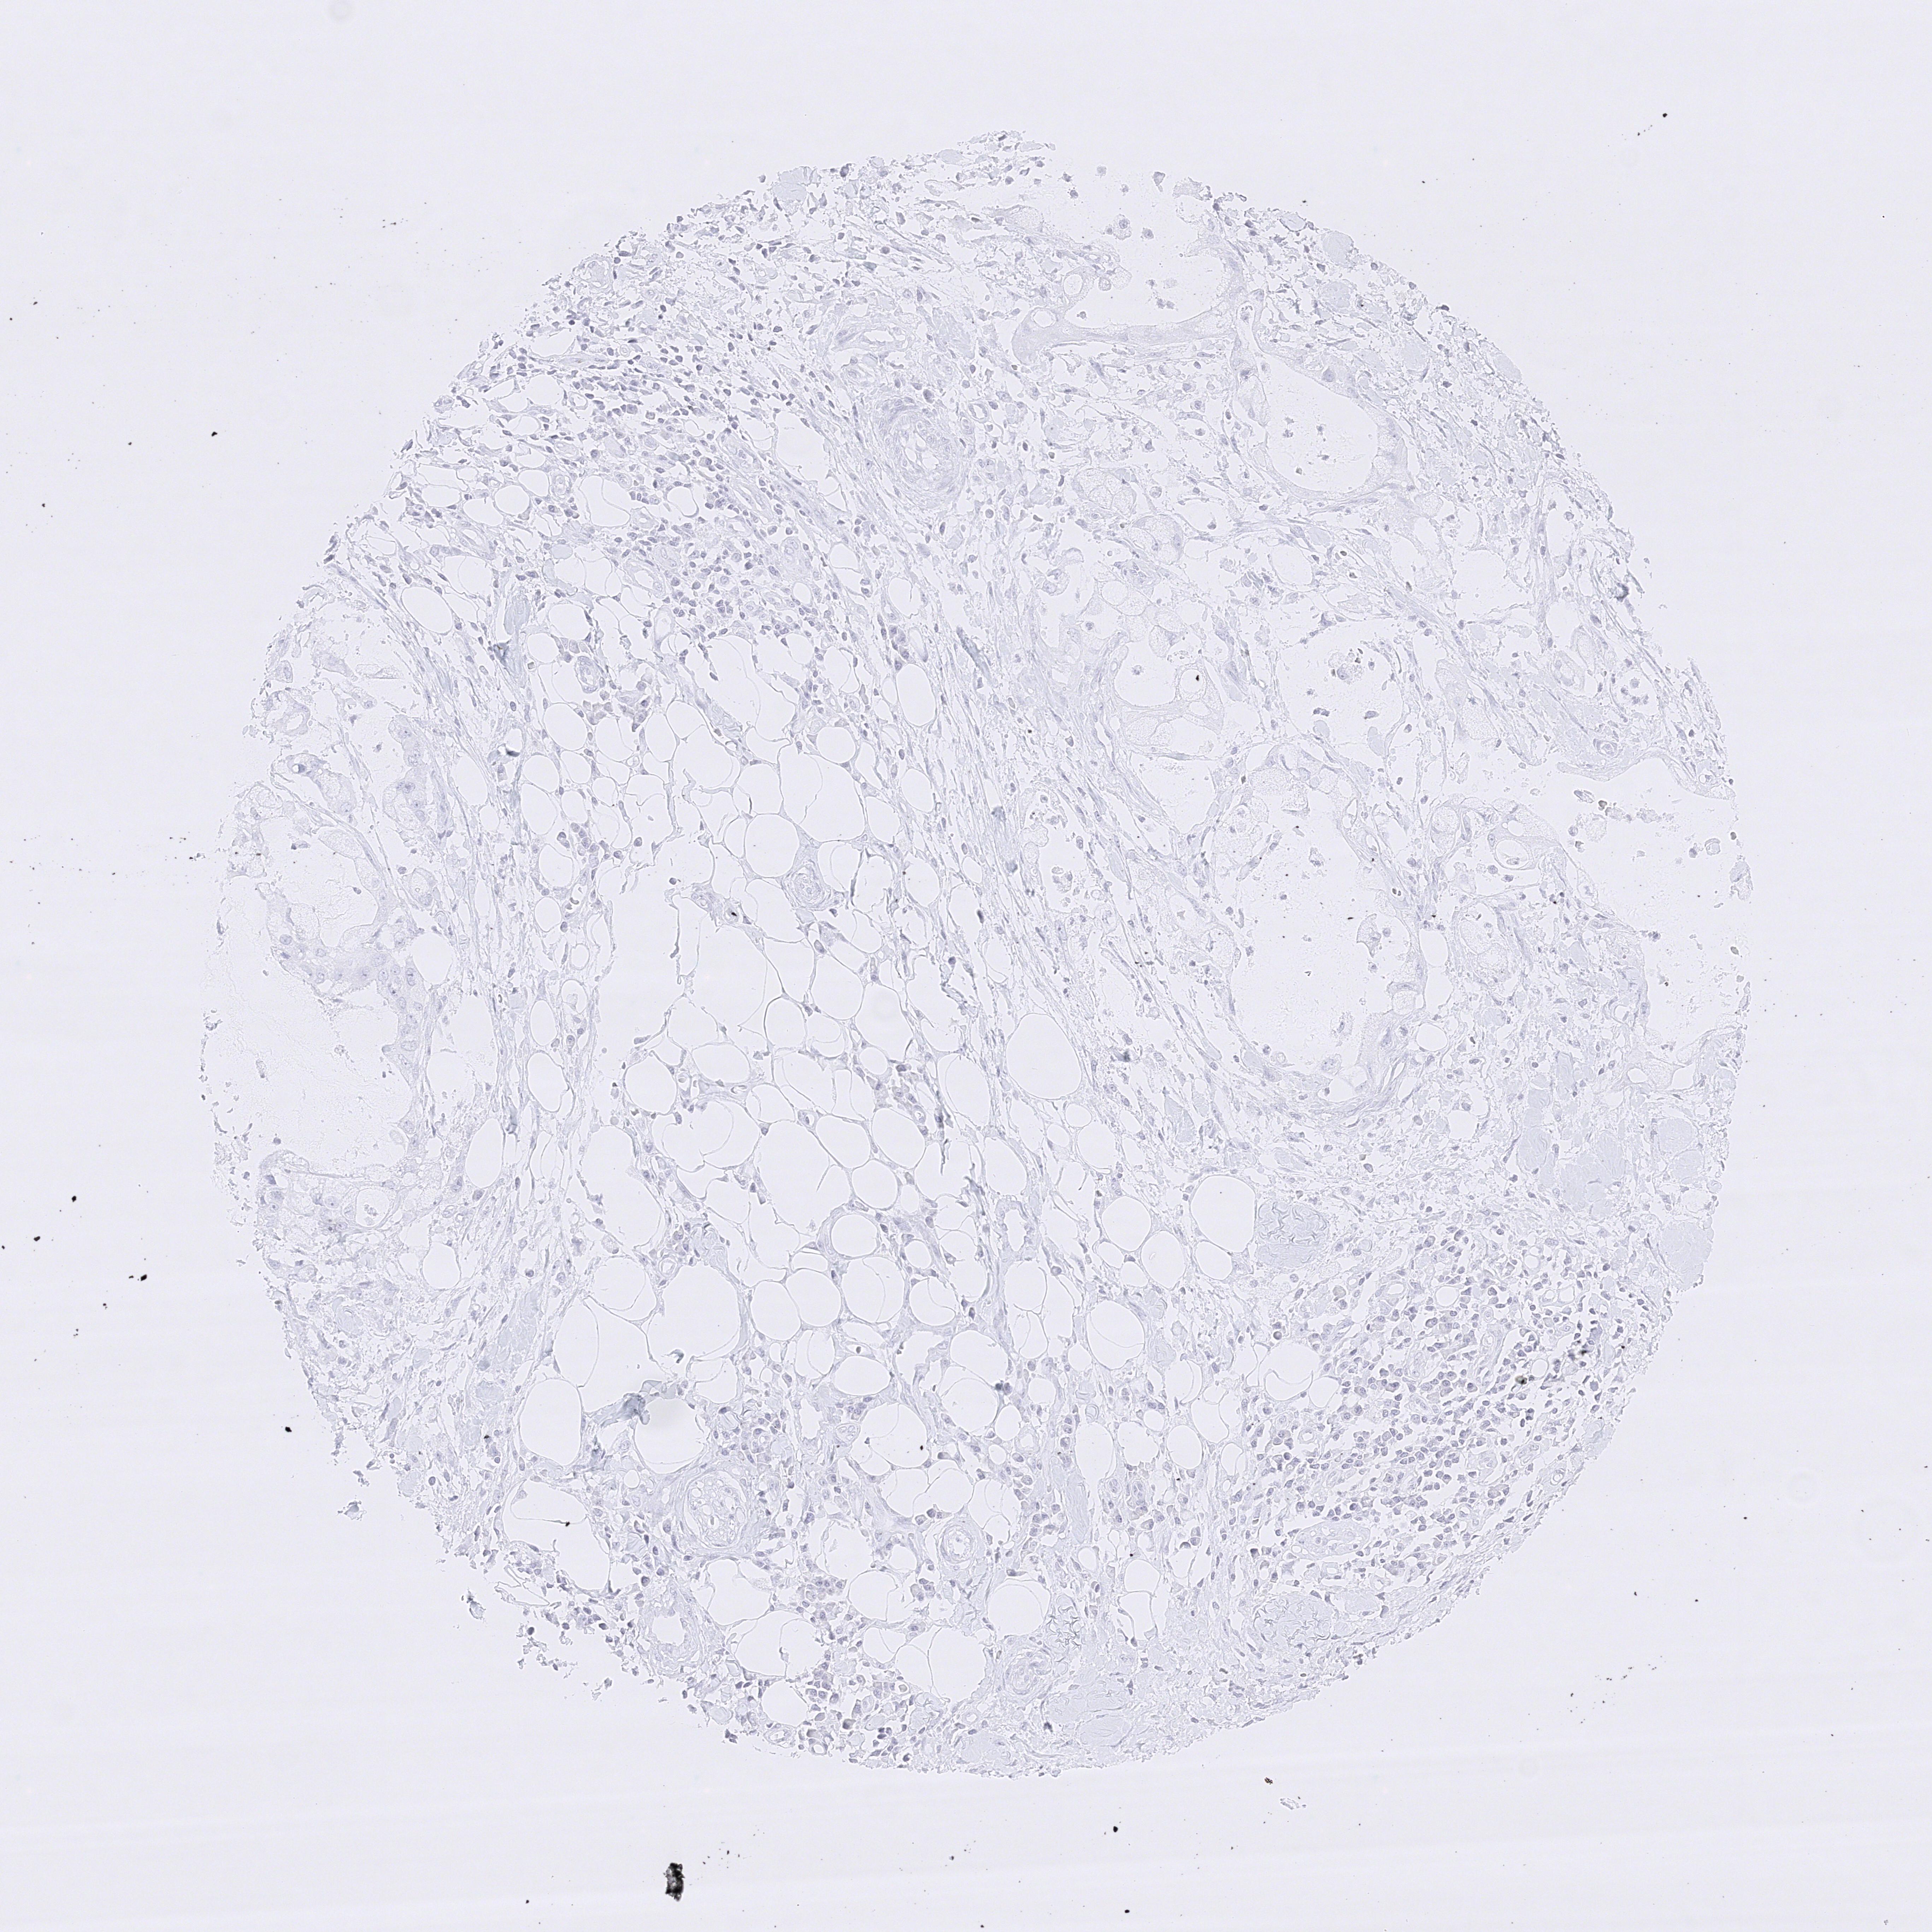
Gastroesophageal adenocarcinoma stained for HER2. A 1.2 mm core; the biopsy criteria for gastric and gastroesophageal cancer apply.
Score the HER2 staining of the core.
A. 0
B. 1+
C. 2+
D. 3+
A. 0